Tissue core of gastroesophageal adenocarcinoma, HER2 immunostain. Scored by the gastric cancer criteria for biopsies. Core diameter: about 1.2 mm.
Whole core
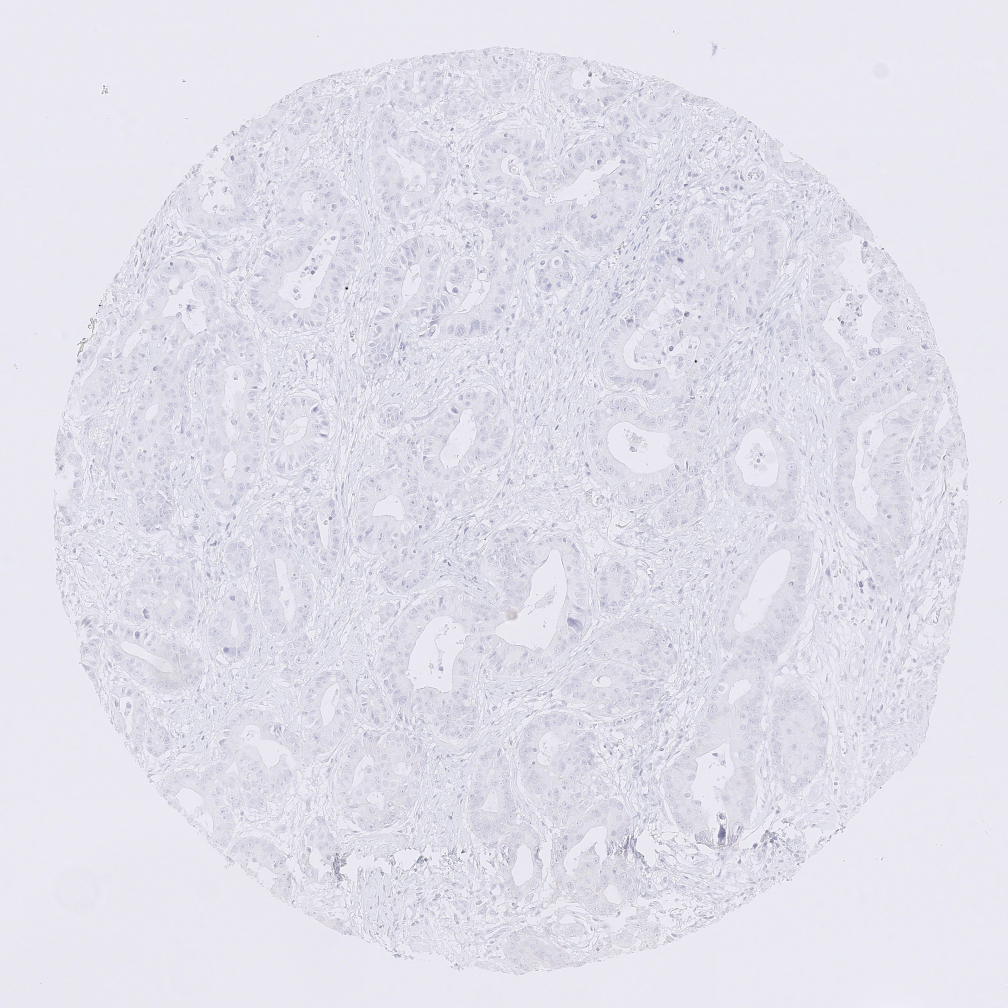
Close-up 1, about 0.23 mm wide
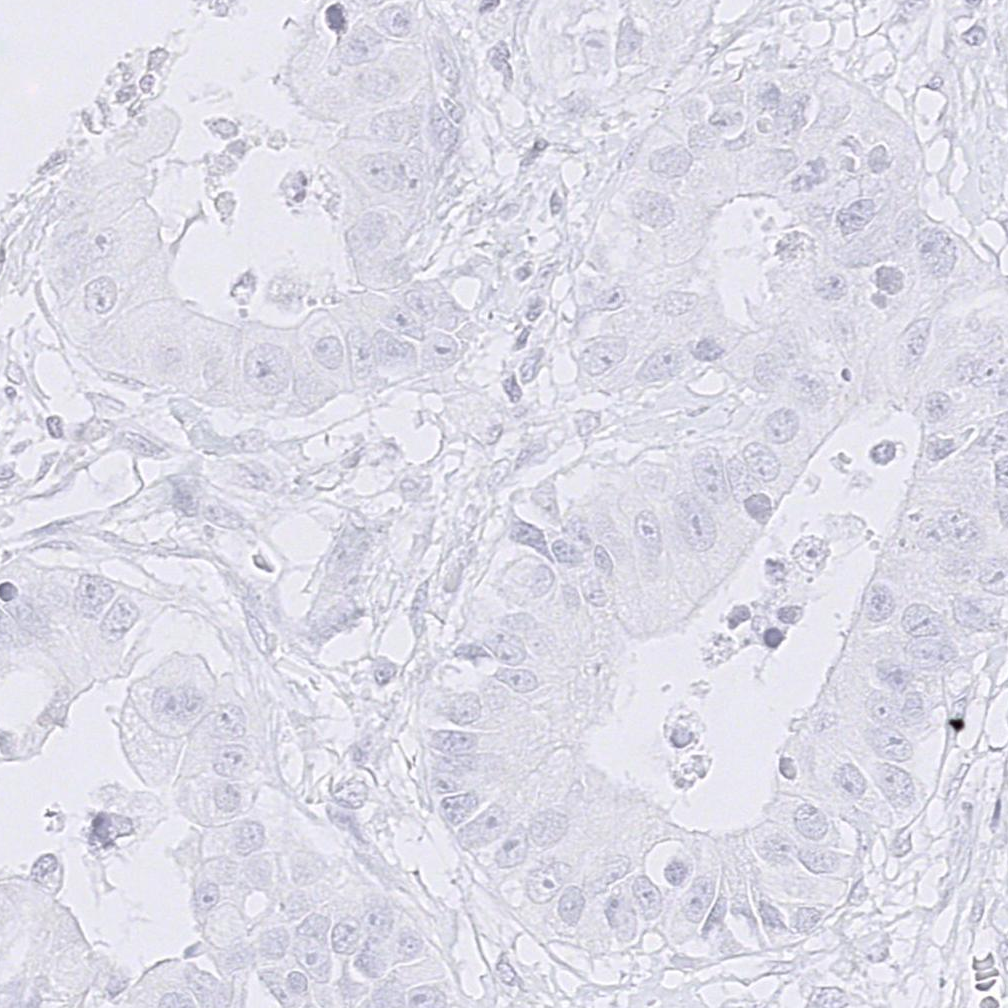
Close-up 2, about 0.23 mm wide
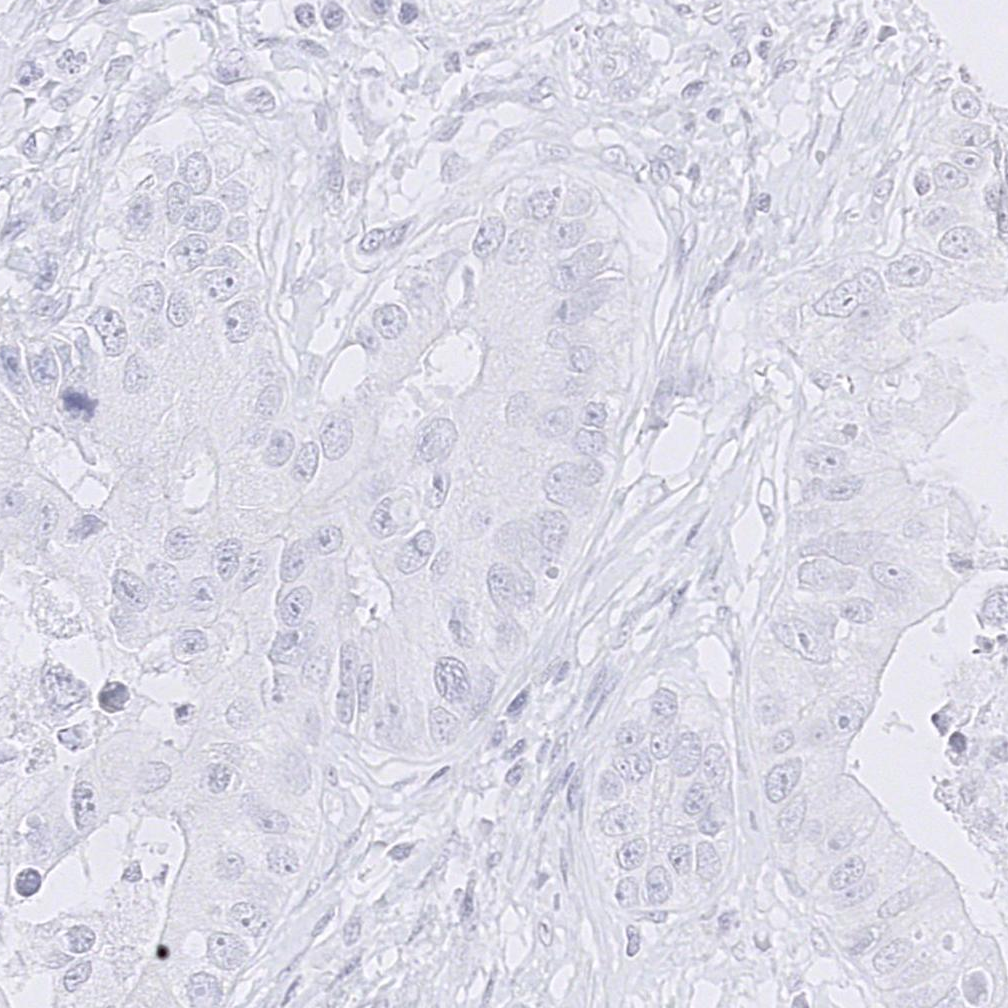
HER2 IHC score: 0, negative. This score means no membrane staining, or staining in fewer than 5 tumor cells.